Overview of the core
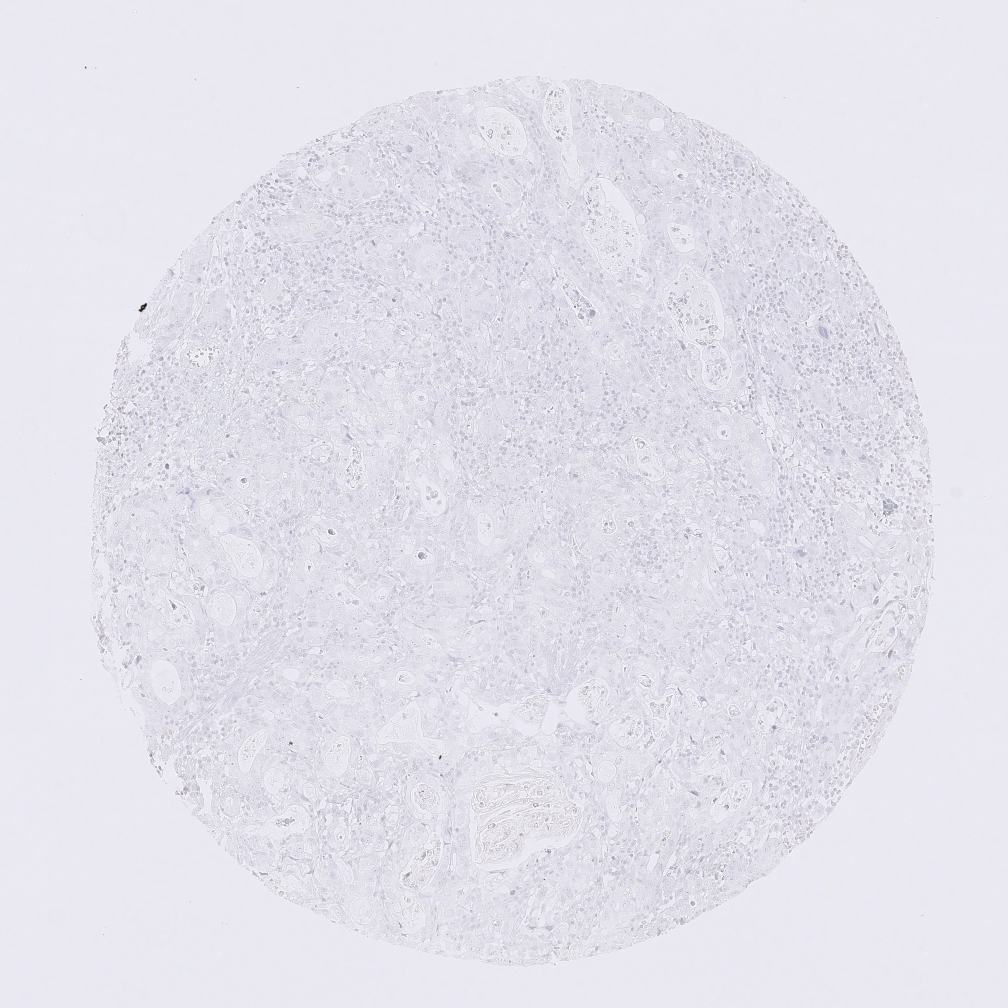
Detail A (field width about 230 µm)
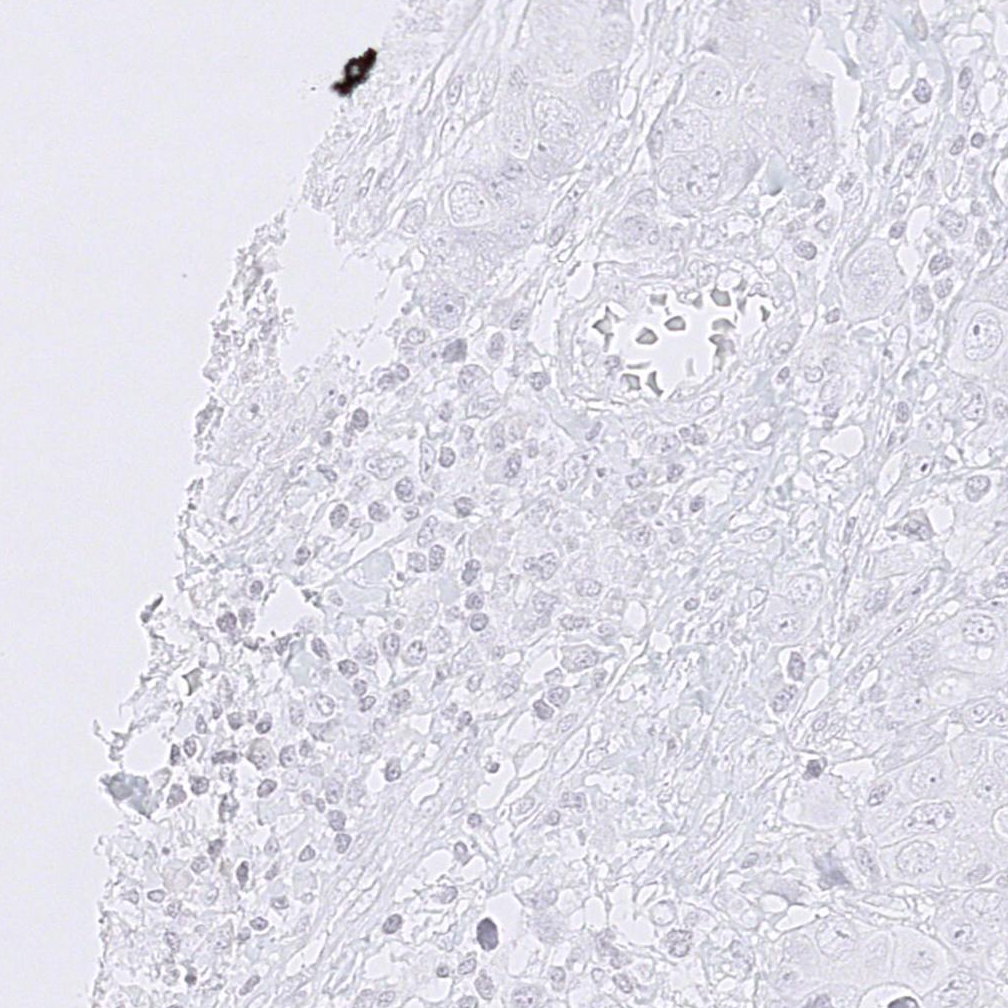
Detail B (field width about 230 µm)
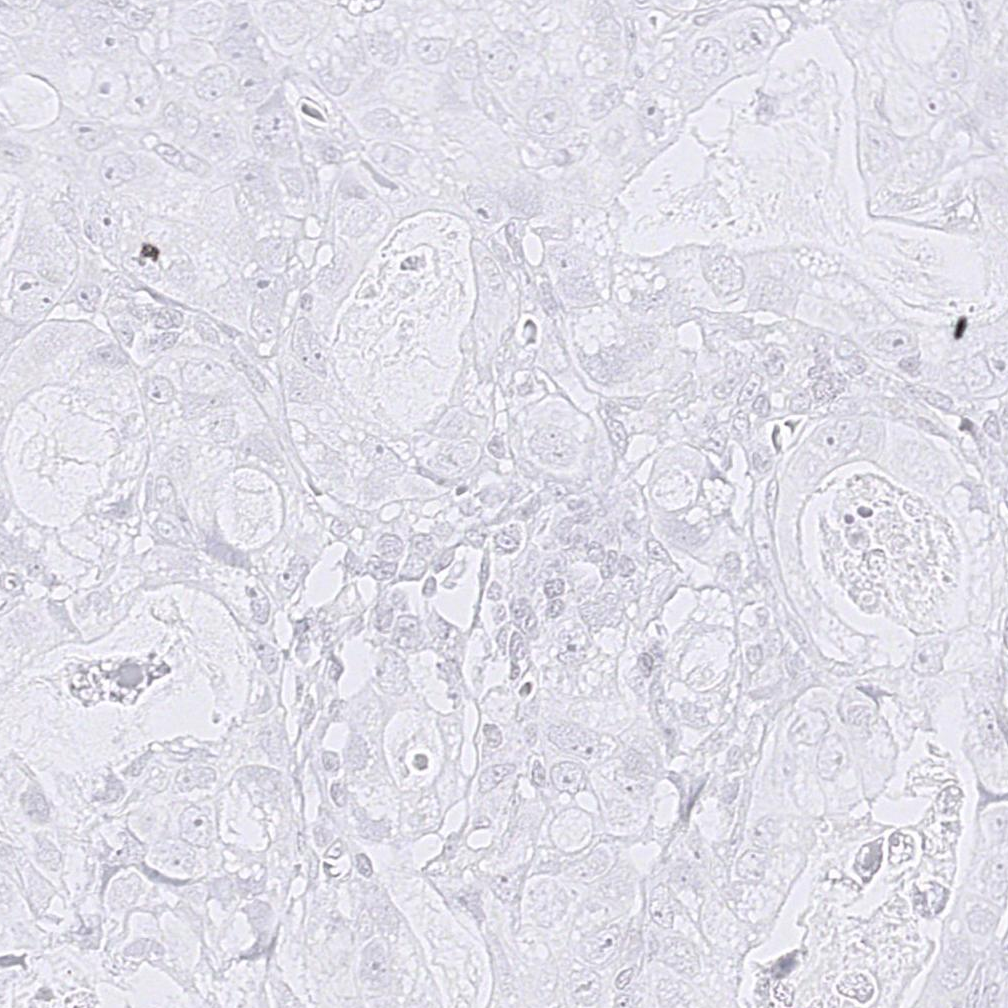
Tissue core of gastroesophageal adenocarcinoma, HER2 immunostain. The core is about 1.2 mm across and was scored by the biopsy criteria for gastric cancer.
HER2 IHC score: 0
Interpretation: negative